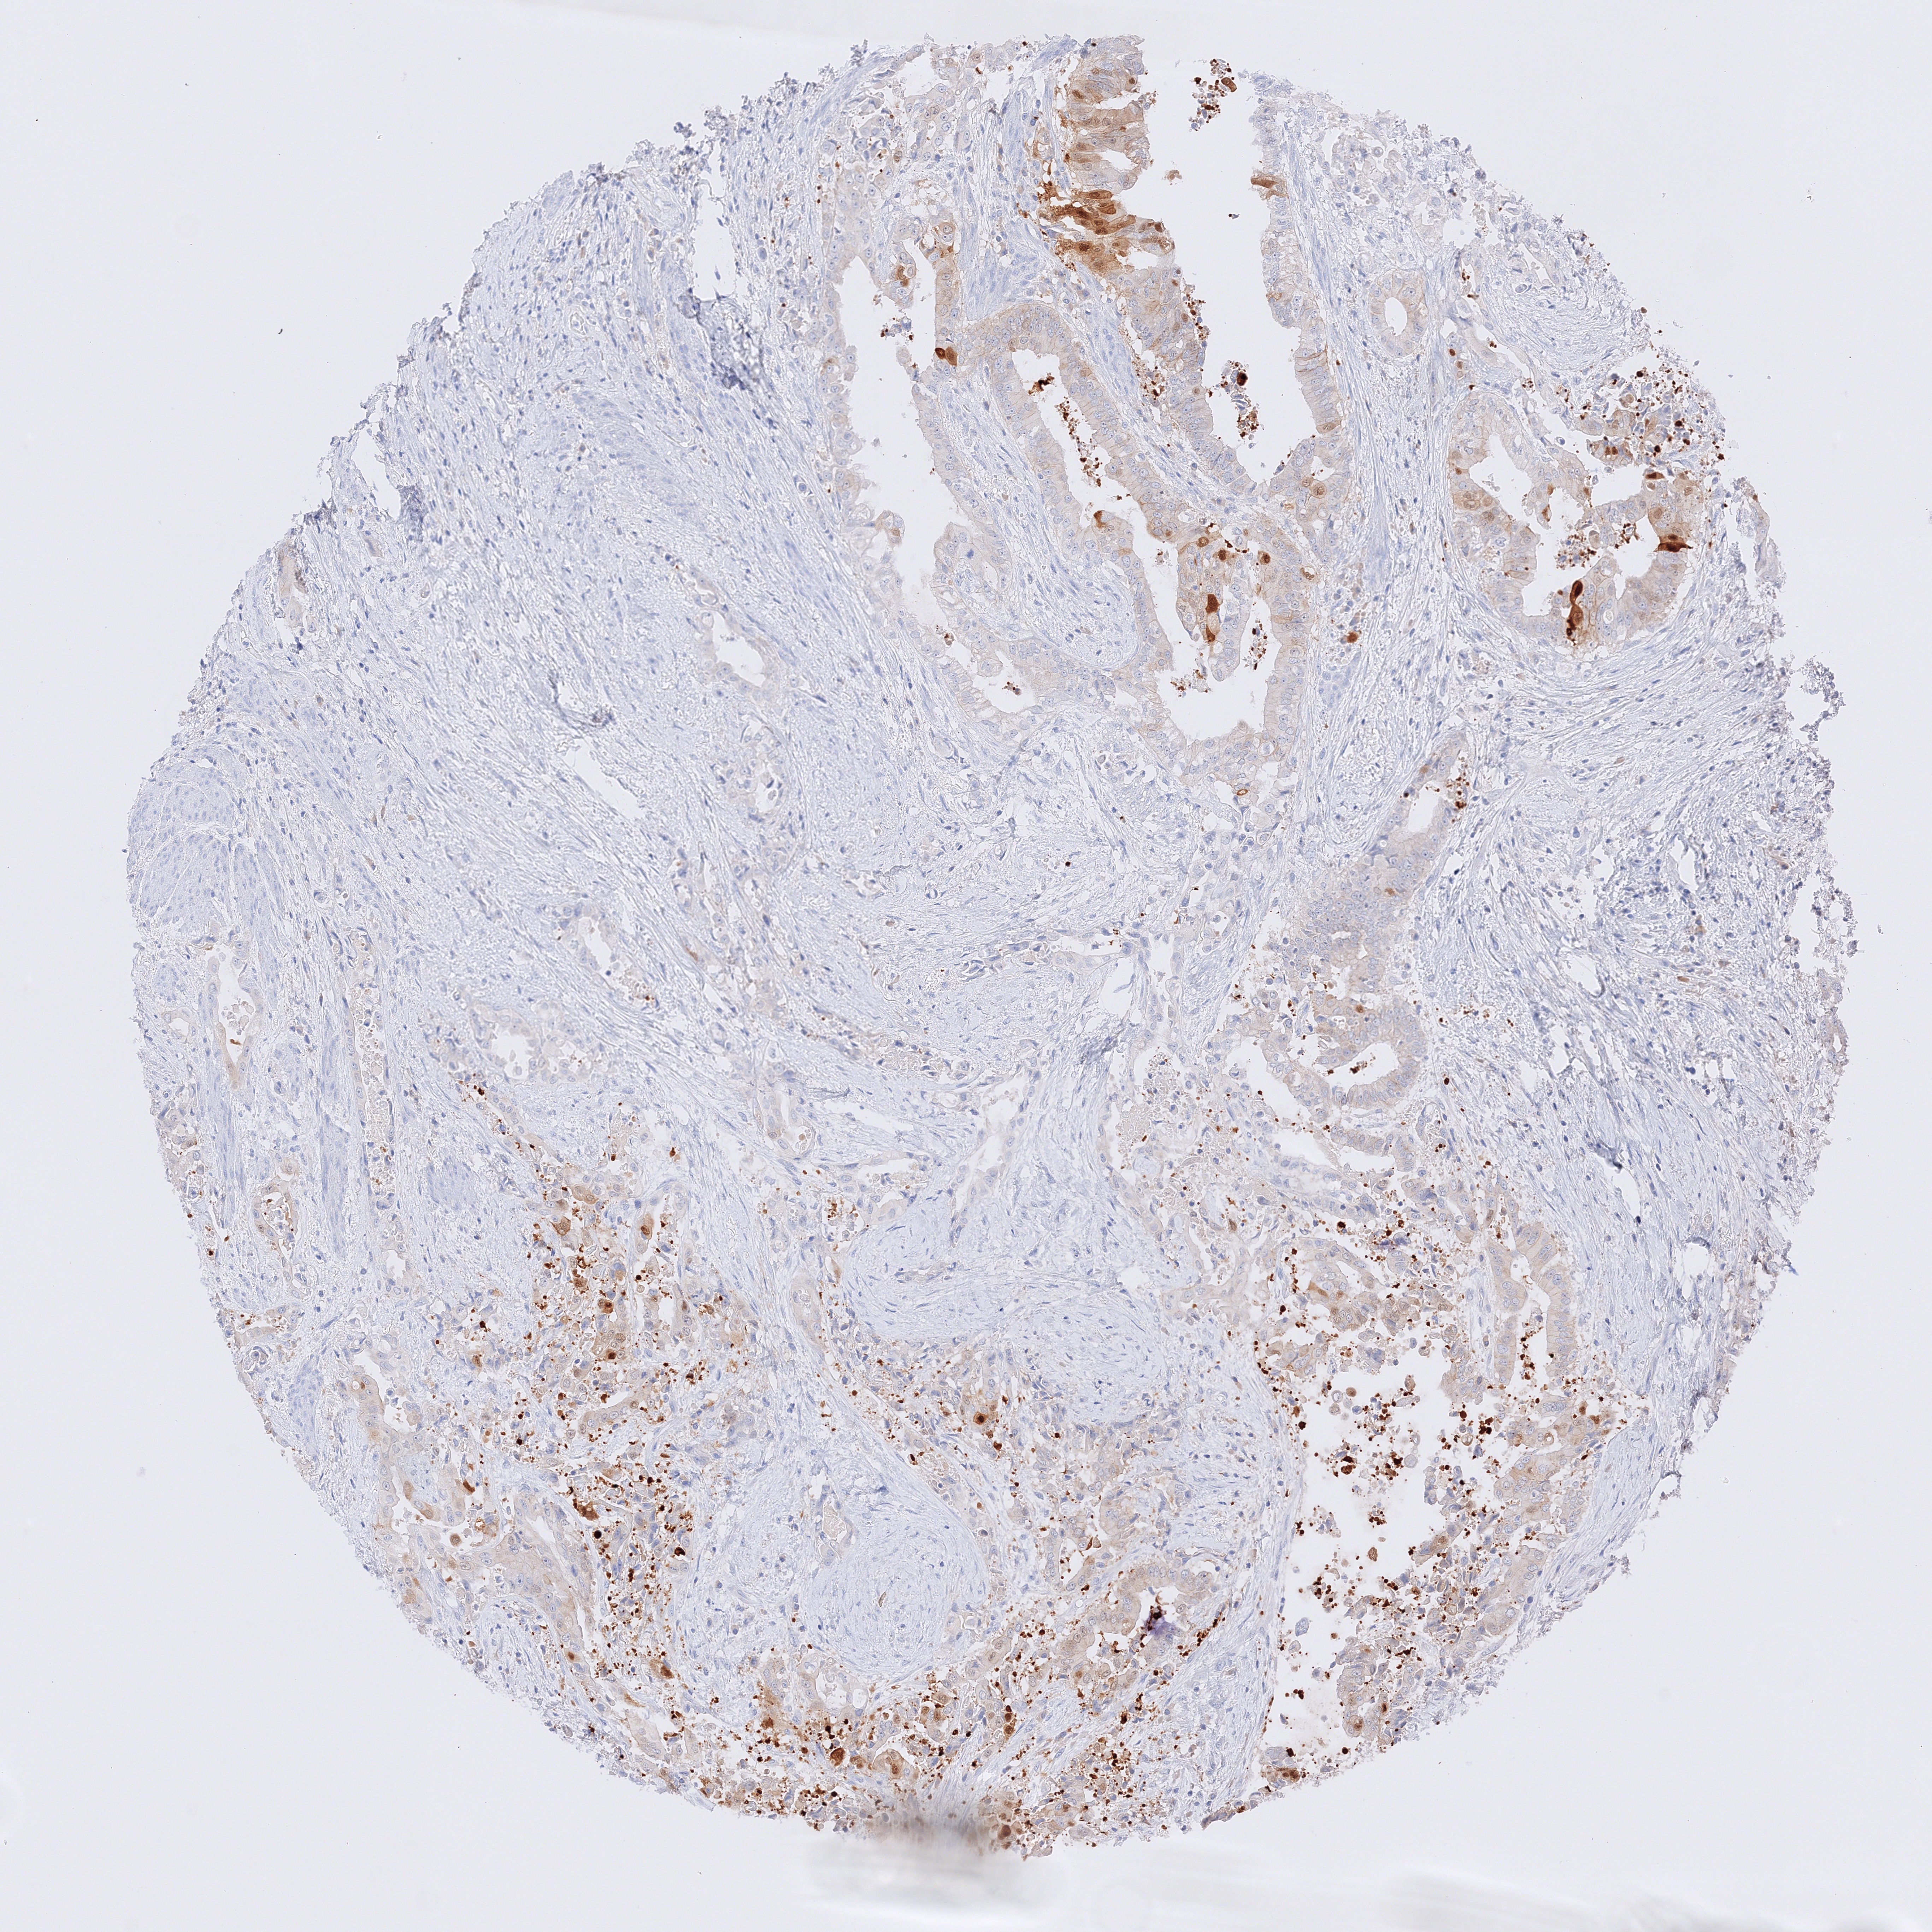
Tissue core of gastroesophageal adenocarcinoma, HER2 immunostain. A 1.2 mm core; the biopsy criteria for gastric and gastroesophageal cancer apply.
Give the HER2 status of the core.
This core's HER2 status is negative.